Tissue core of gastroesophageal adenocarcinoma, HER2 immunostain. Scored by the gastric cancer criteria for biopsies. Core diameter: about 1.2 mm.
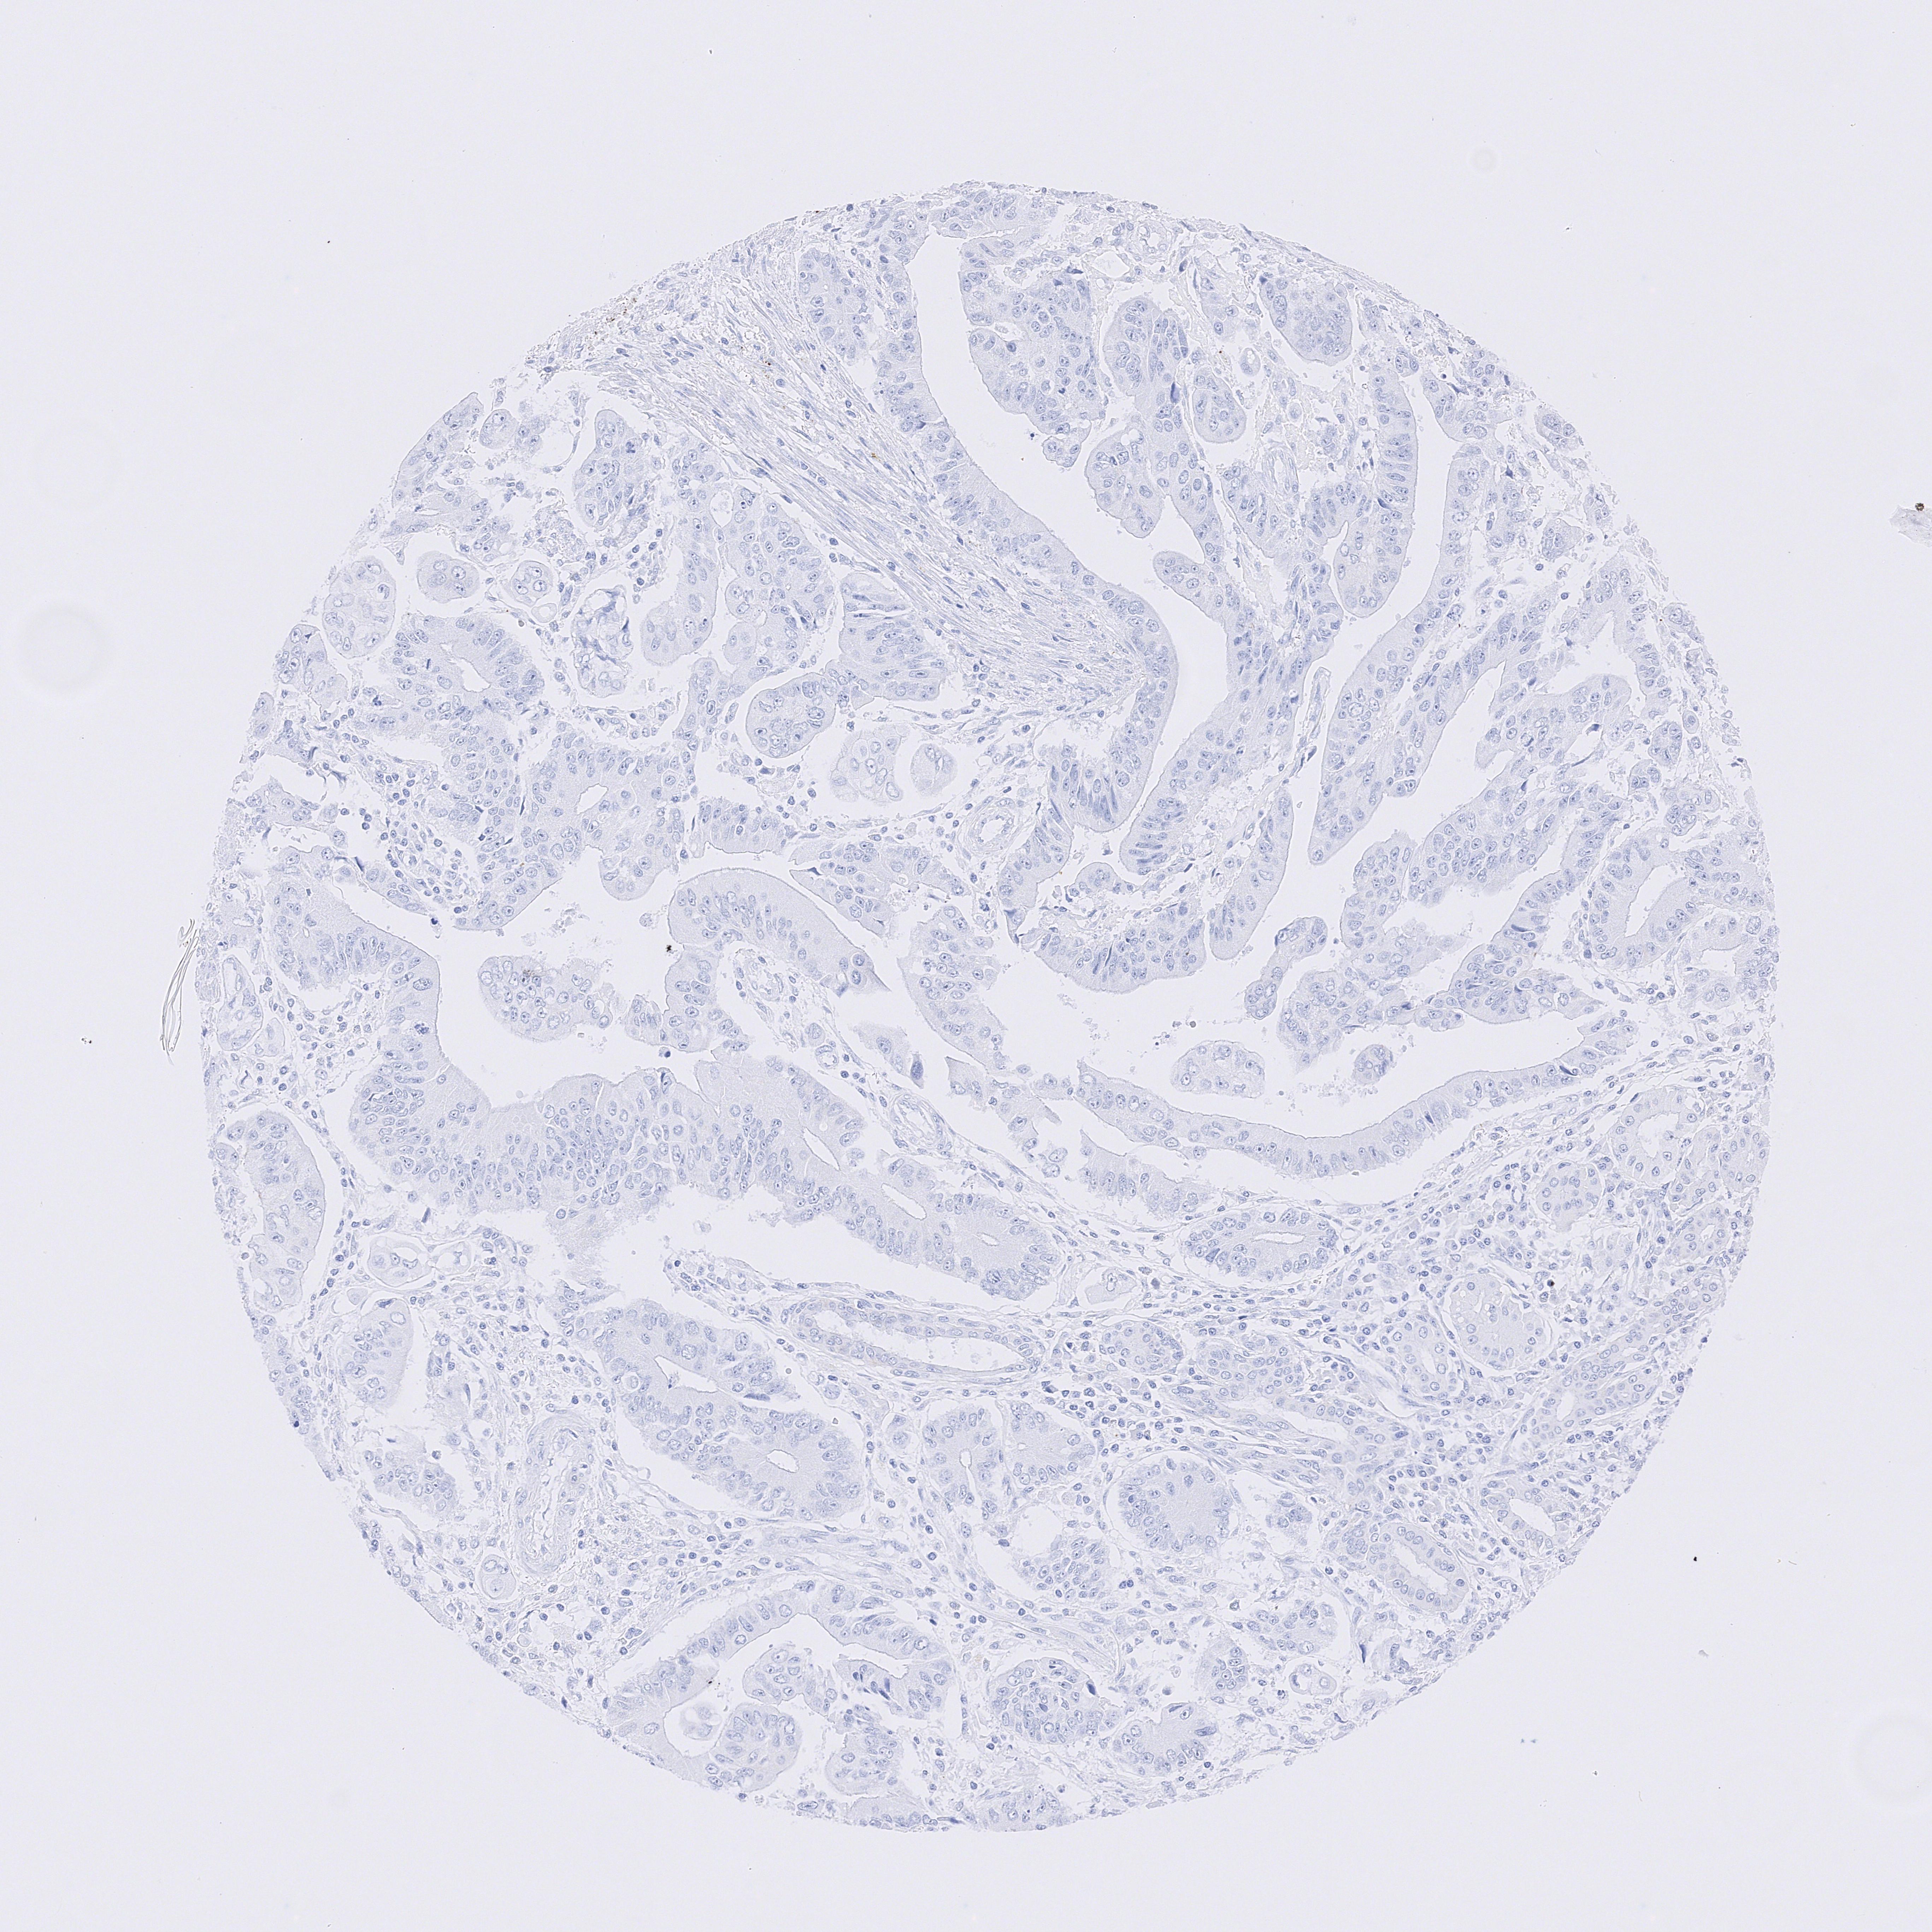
Score 0, which is negative.